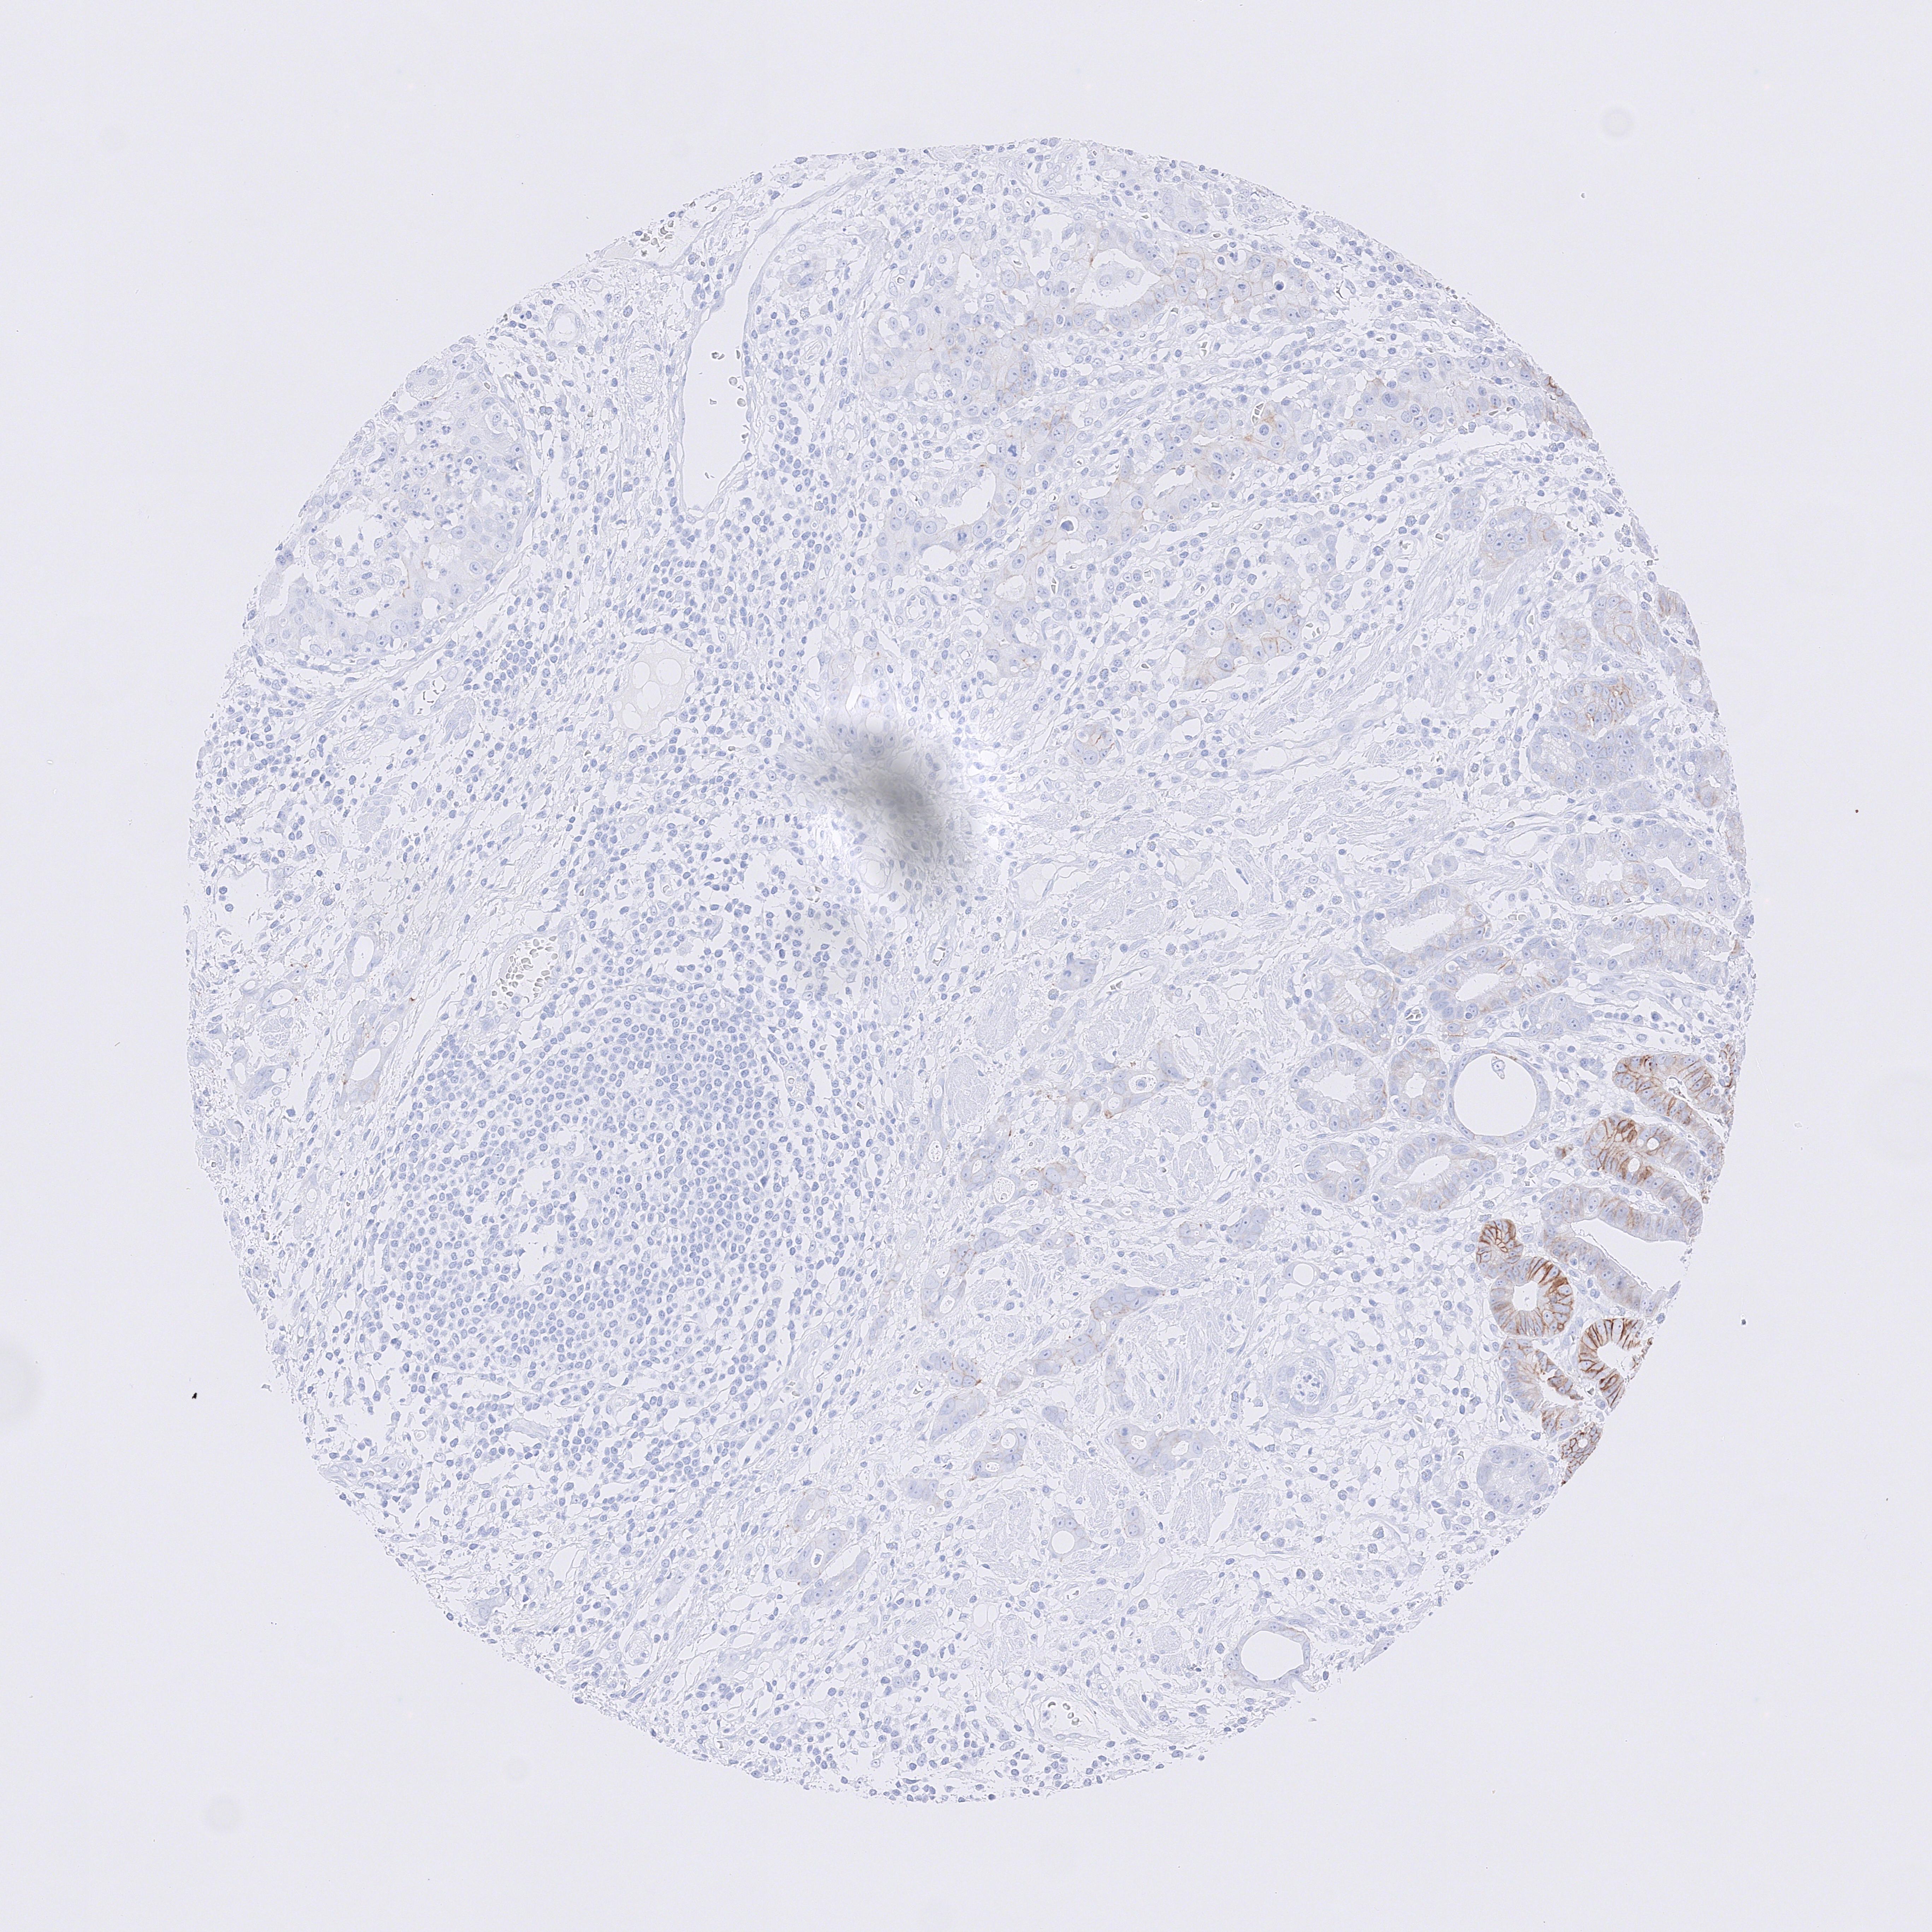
Tissue core of gastroesophageal adenocarcinoma, HER2 immunostain.
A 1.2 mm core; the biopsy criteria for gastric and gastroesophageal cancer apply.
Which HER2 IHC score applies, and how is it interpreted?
Equivocal for HER2 by immunohistochemistry (score 2+).
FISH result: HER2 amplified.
The final HER2 status is positive.